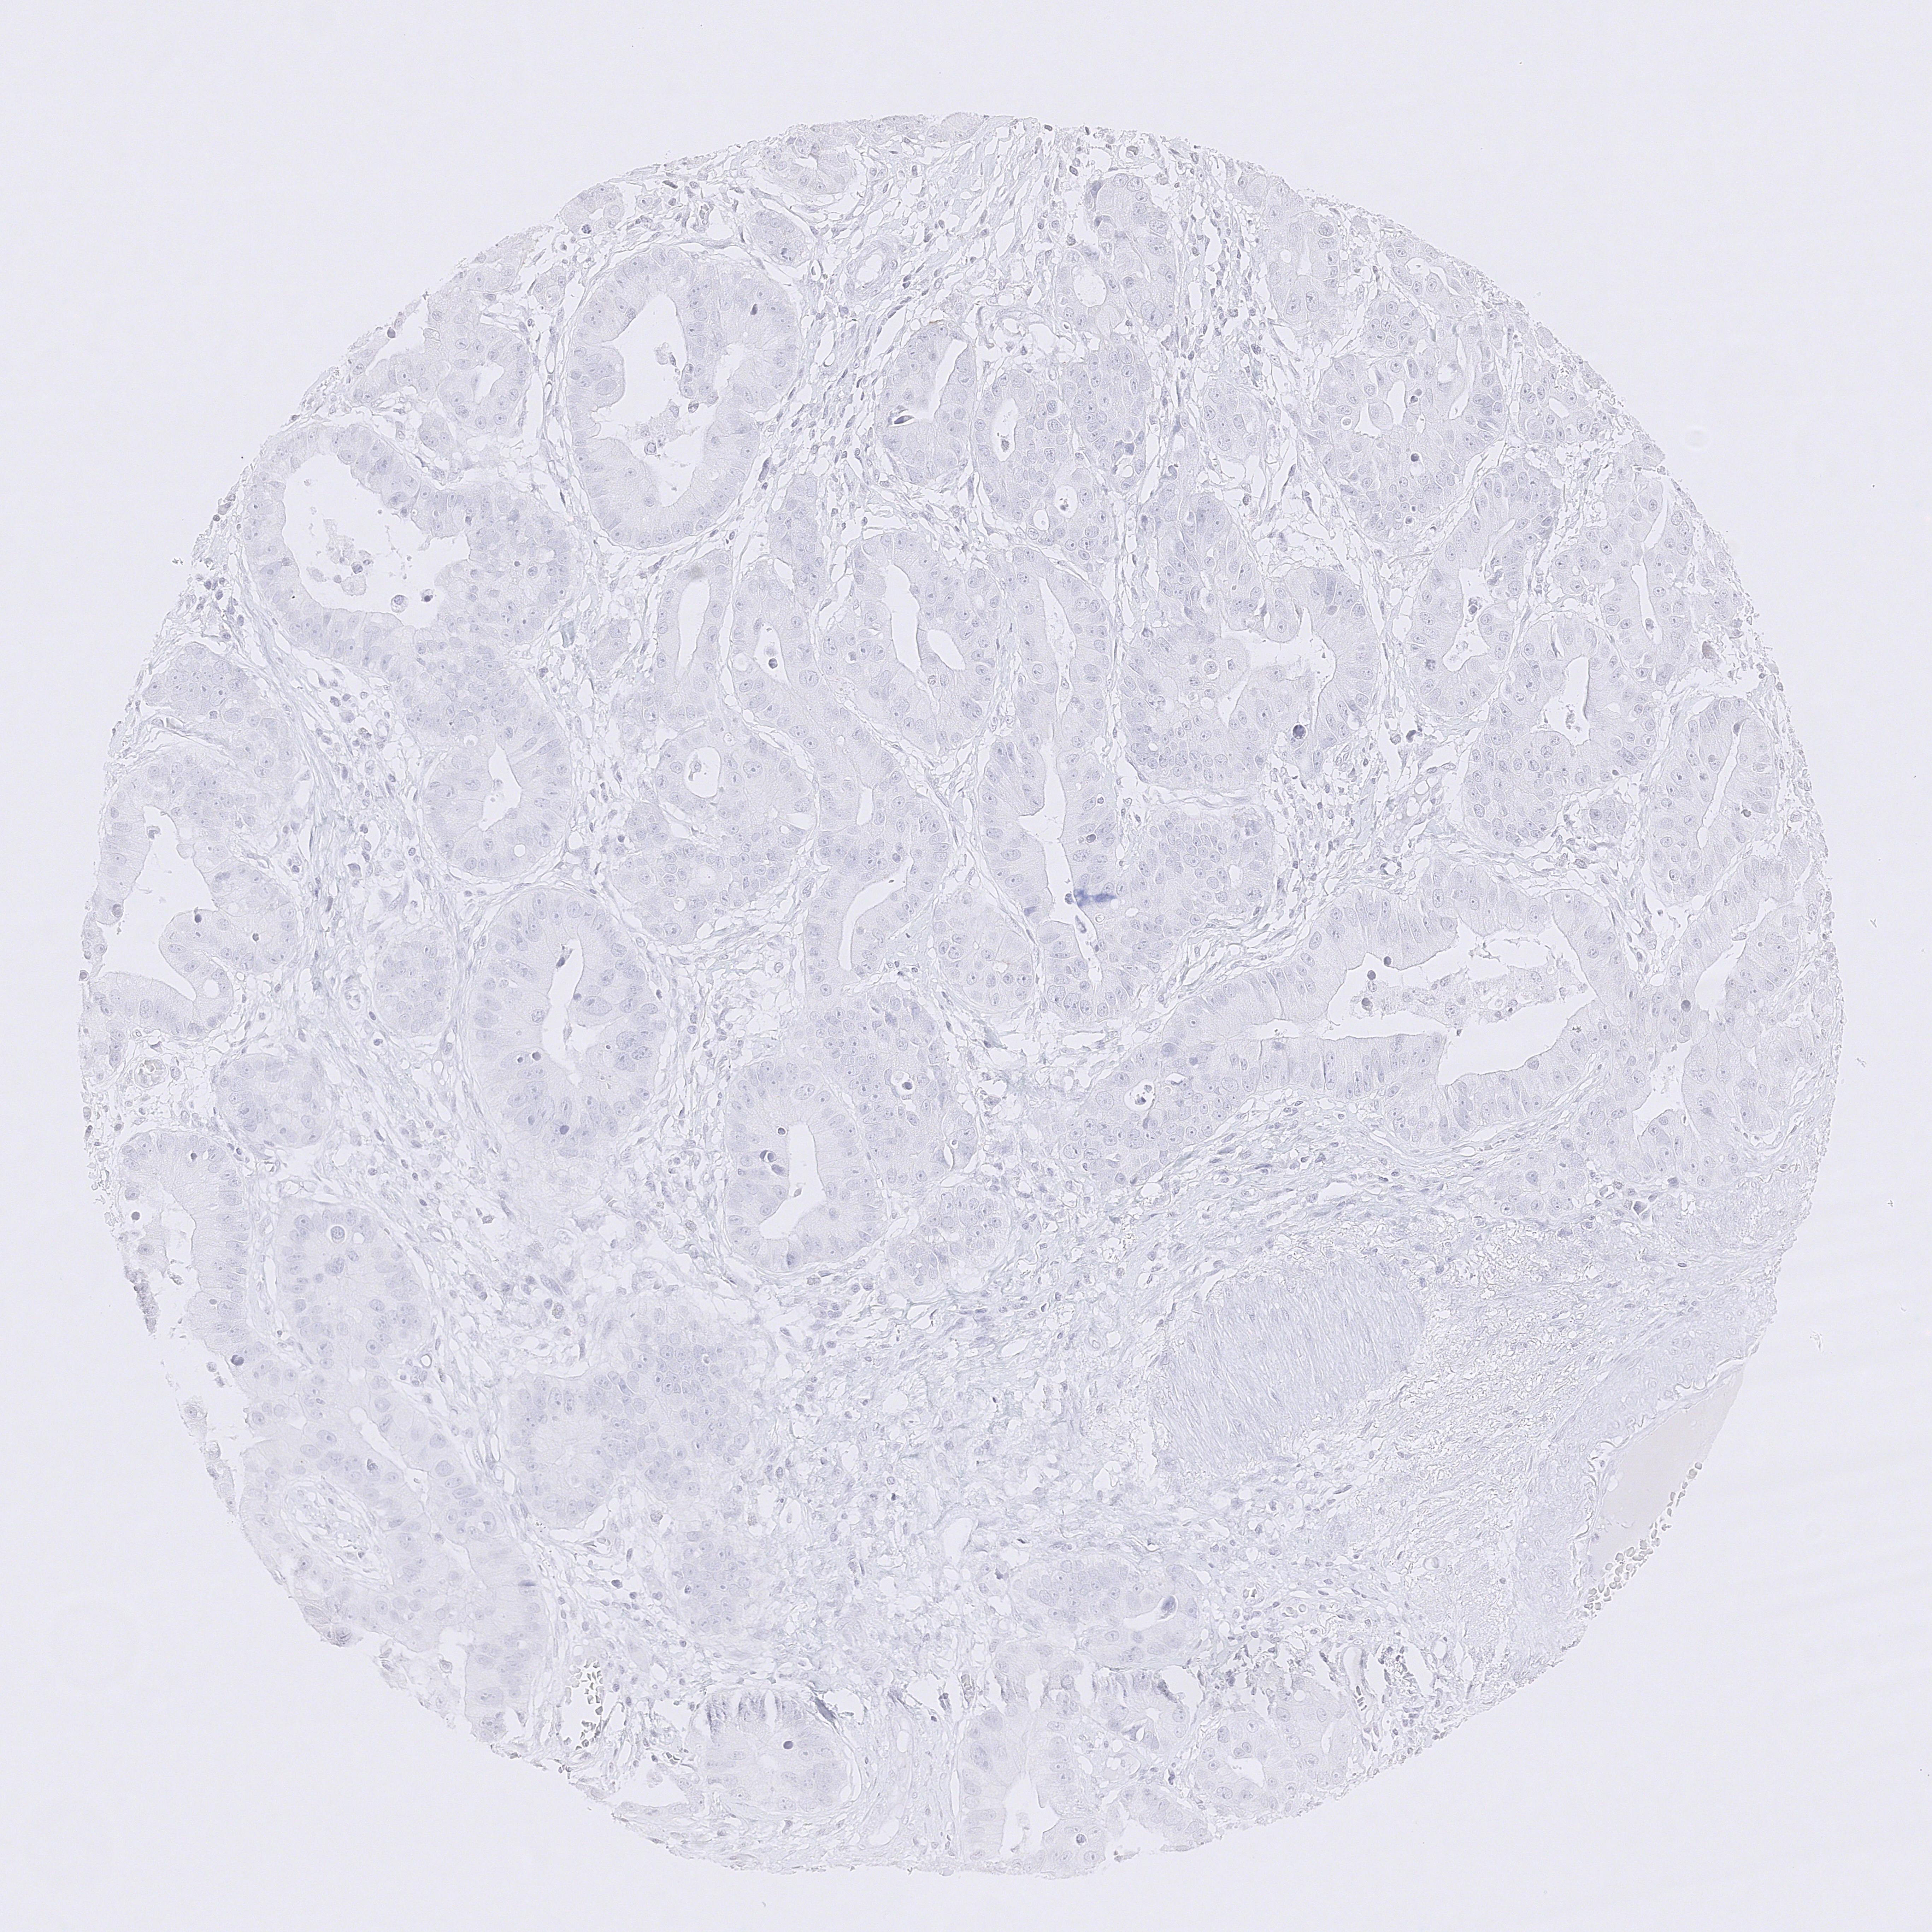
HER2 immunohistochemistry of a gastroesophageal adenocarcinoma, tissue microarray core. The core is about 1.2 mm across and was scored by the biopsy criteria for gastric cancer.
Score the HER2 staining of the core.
Negative for HER2 by immunohistochemistry (score 0).